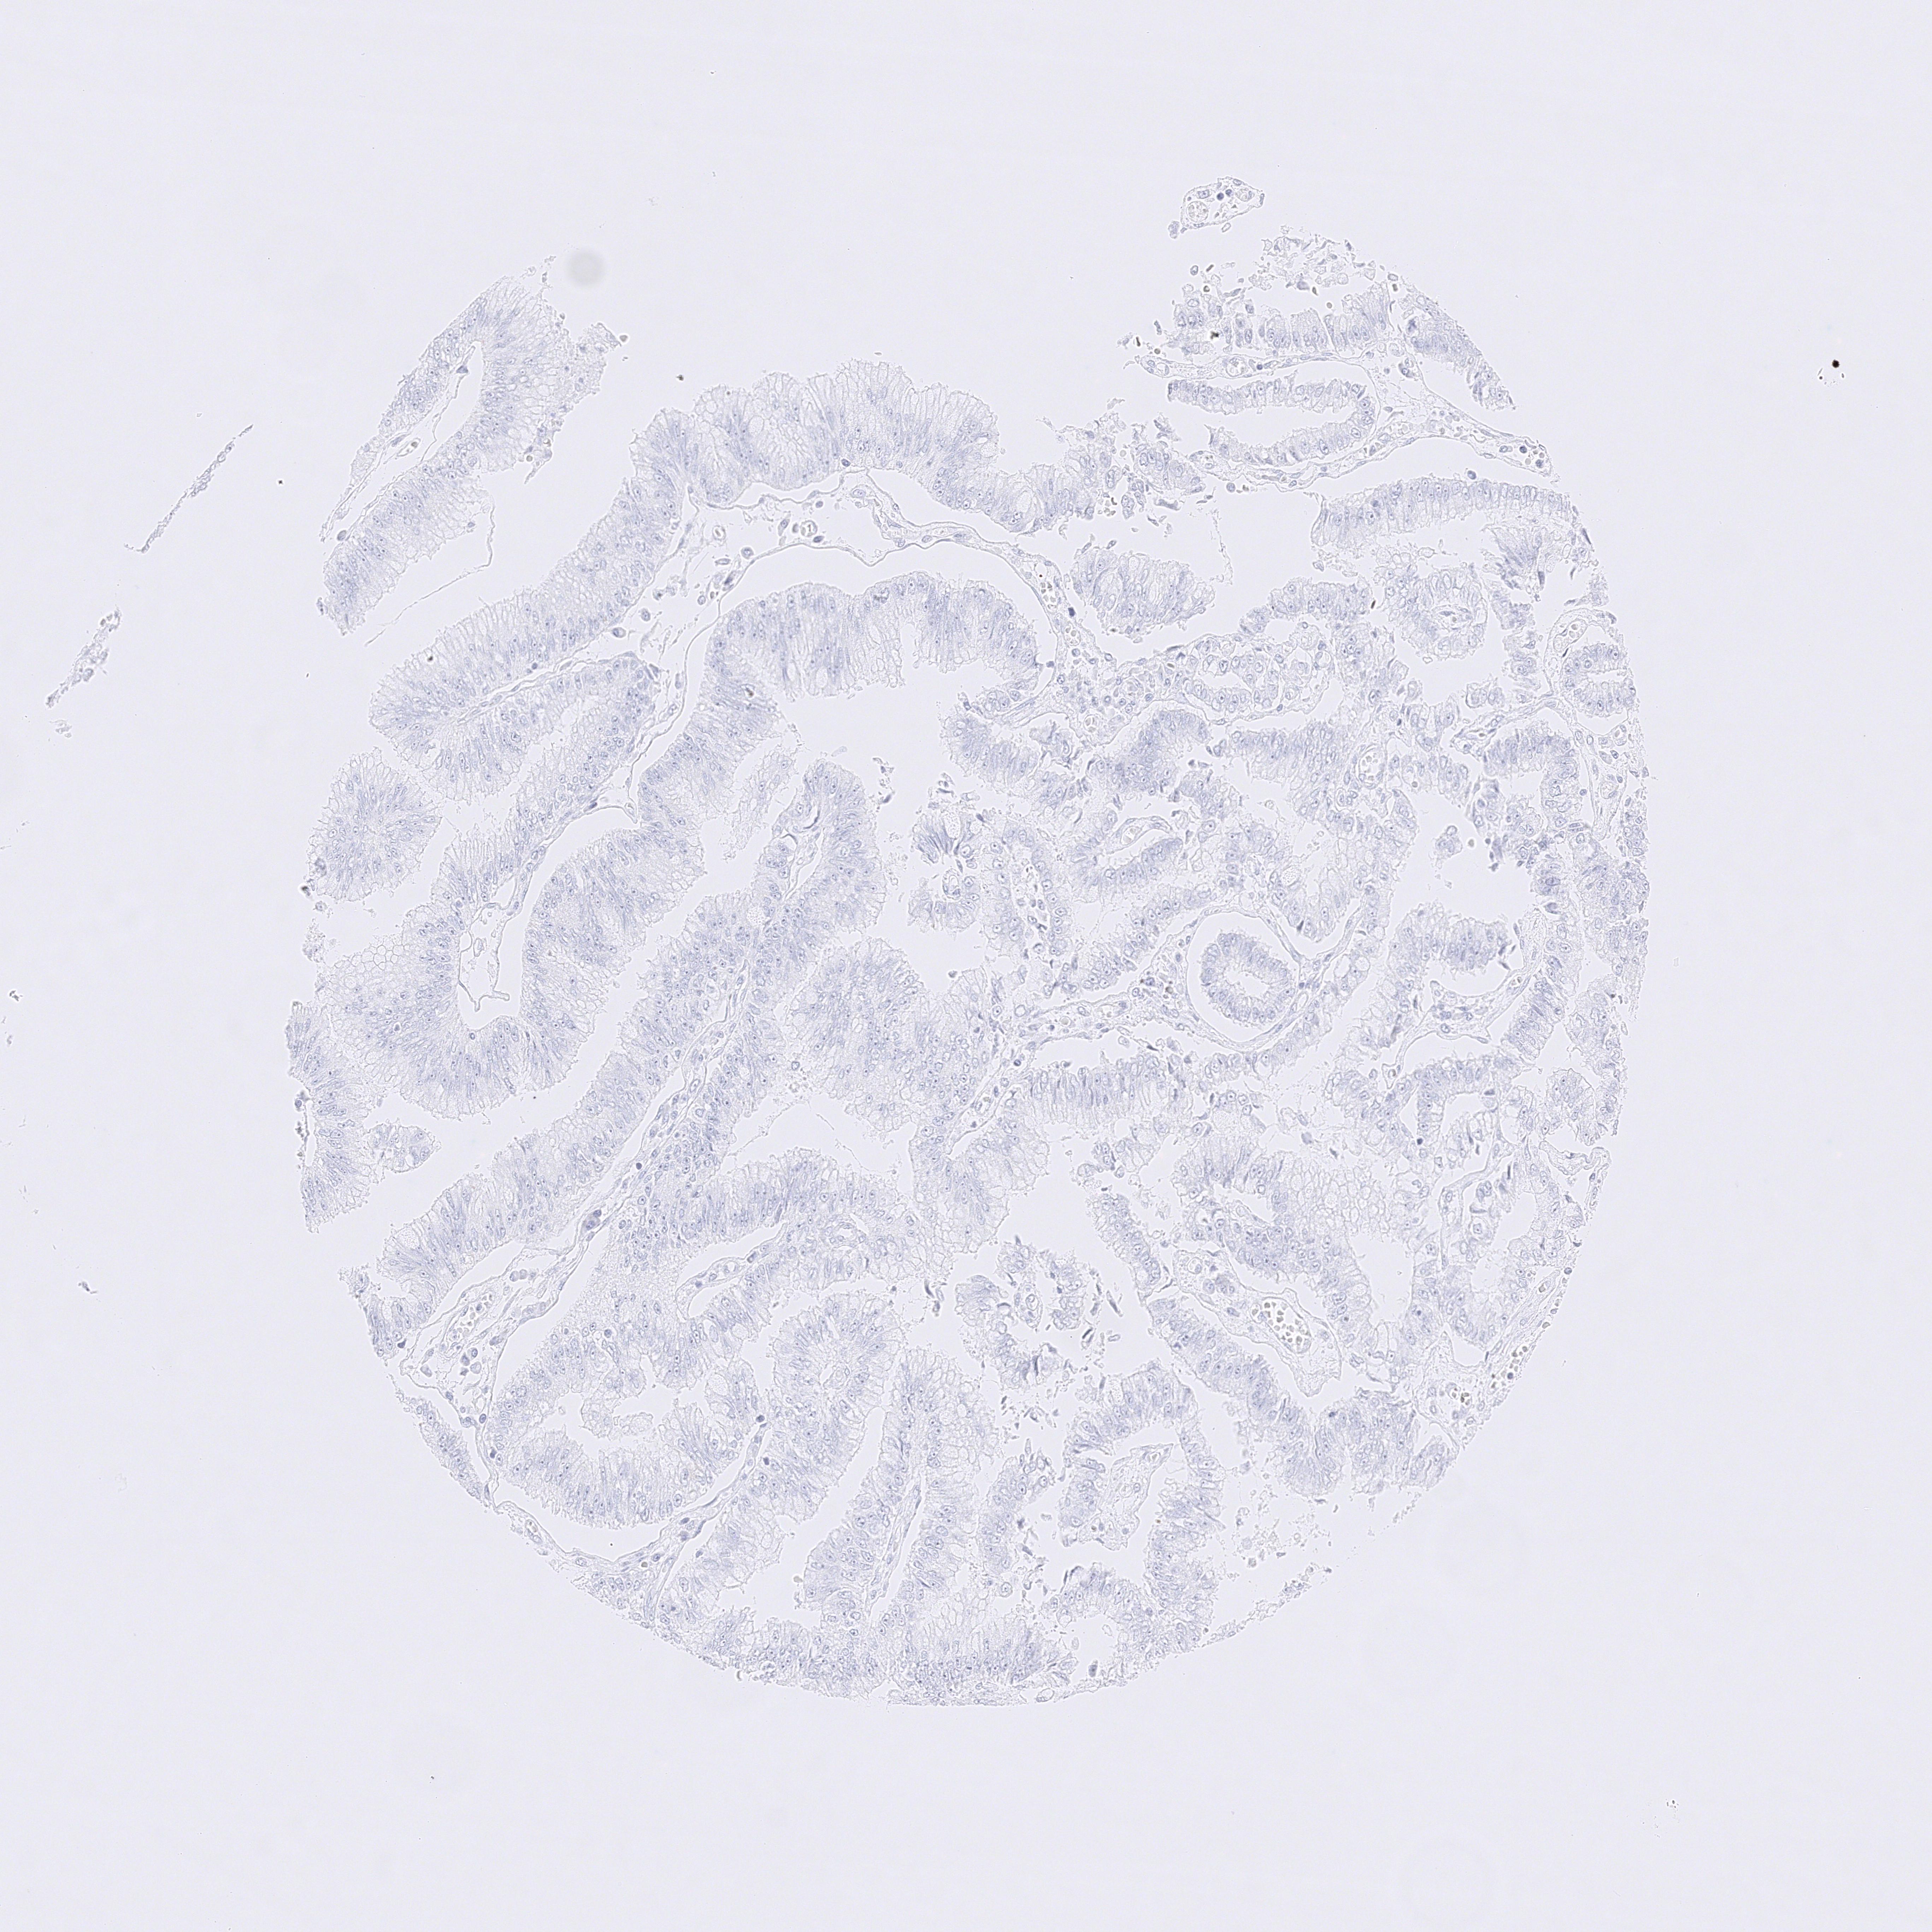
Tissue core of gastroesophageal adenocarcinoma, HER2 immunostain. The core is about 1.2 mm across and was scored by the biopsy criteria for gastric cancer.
IHC score: 0 (negative).